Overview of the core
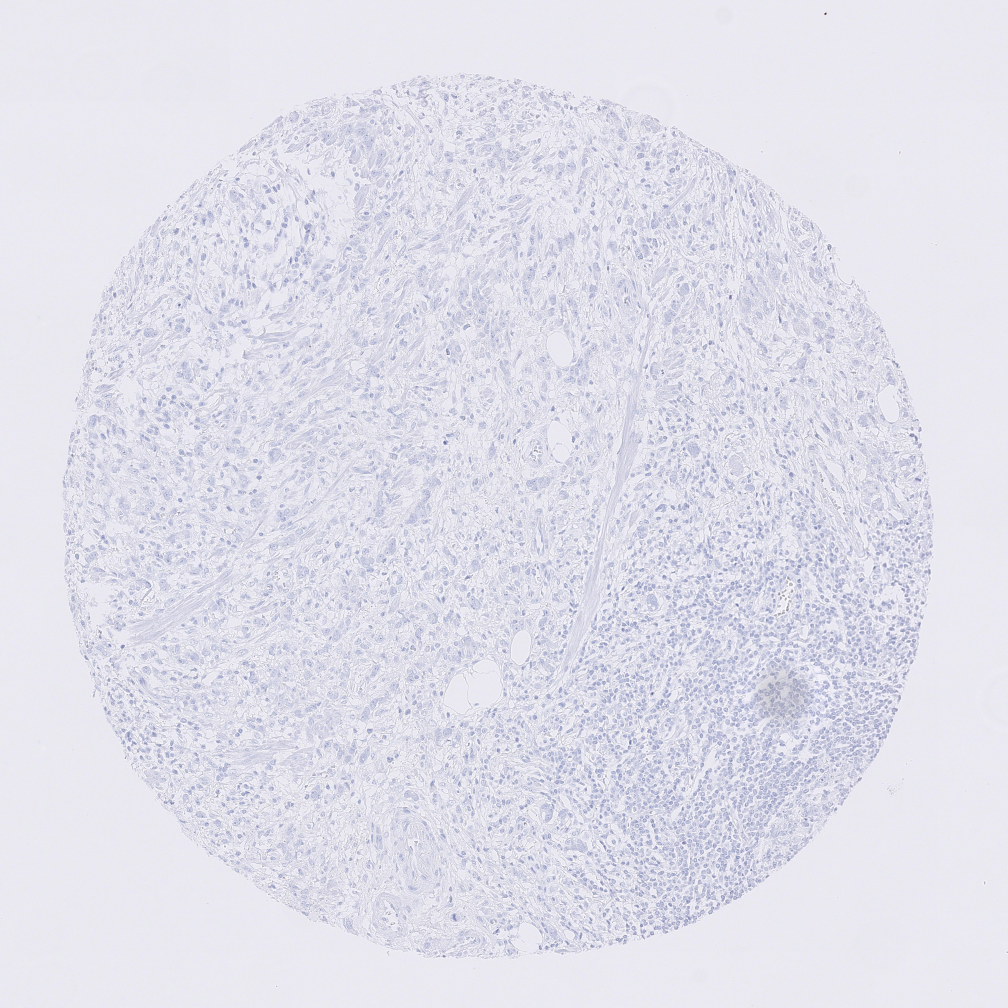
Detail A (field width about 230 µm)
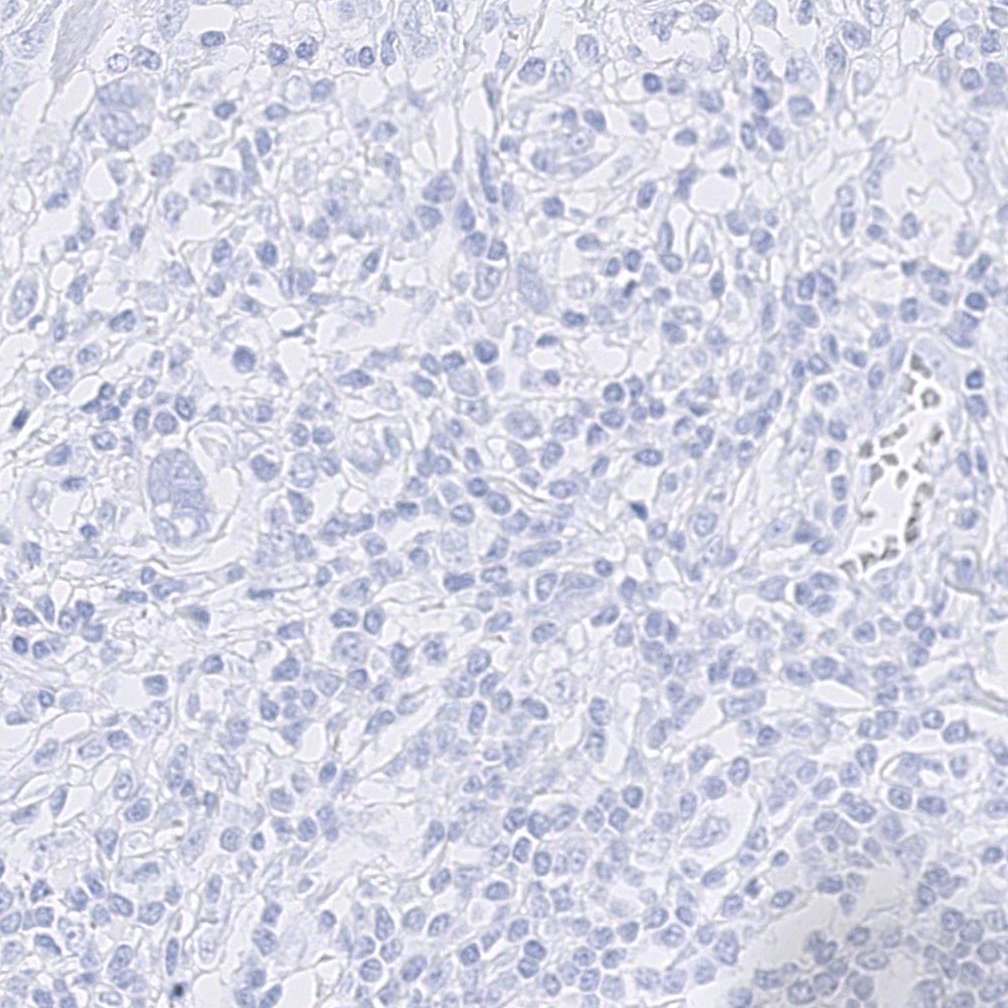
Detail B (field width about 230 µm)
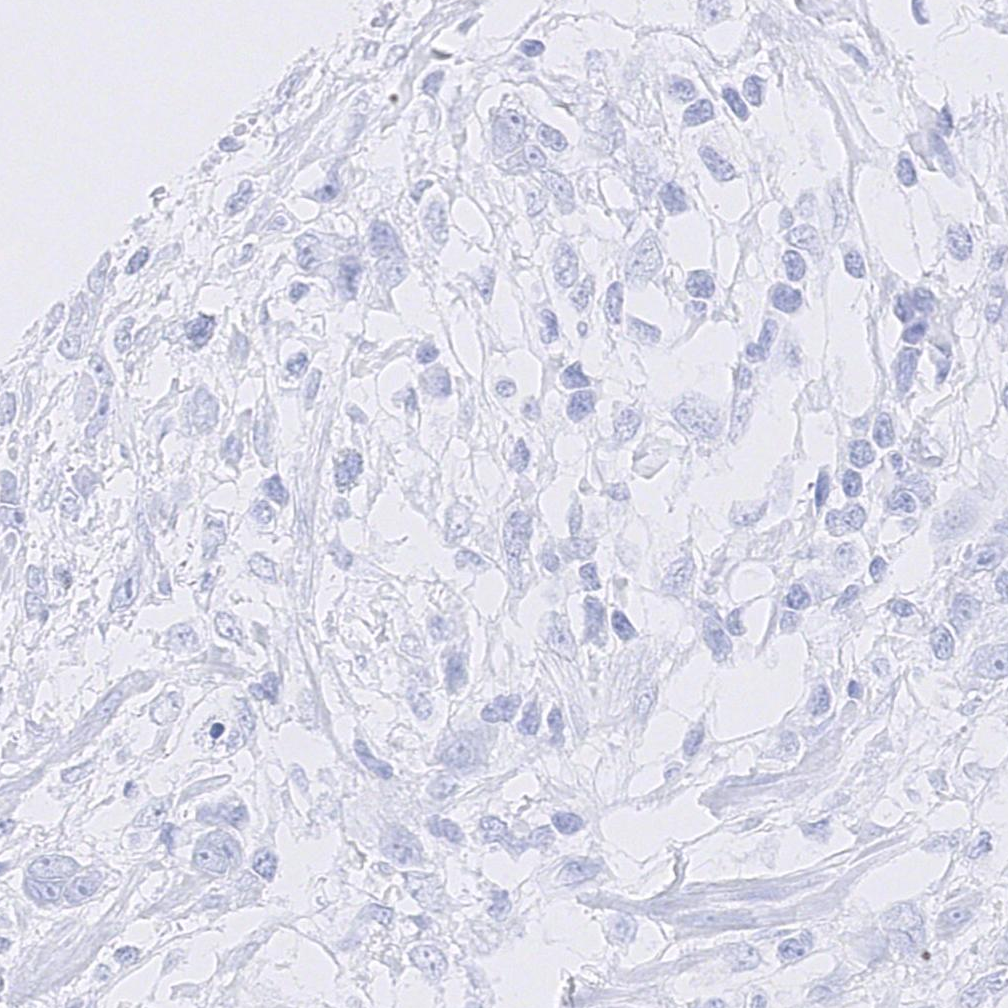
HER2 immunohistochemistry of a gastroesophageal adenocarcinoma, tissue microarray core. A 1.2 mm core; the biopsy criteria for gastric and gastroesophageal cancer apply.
IHC score: 0
Interpretation: negative